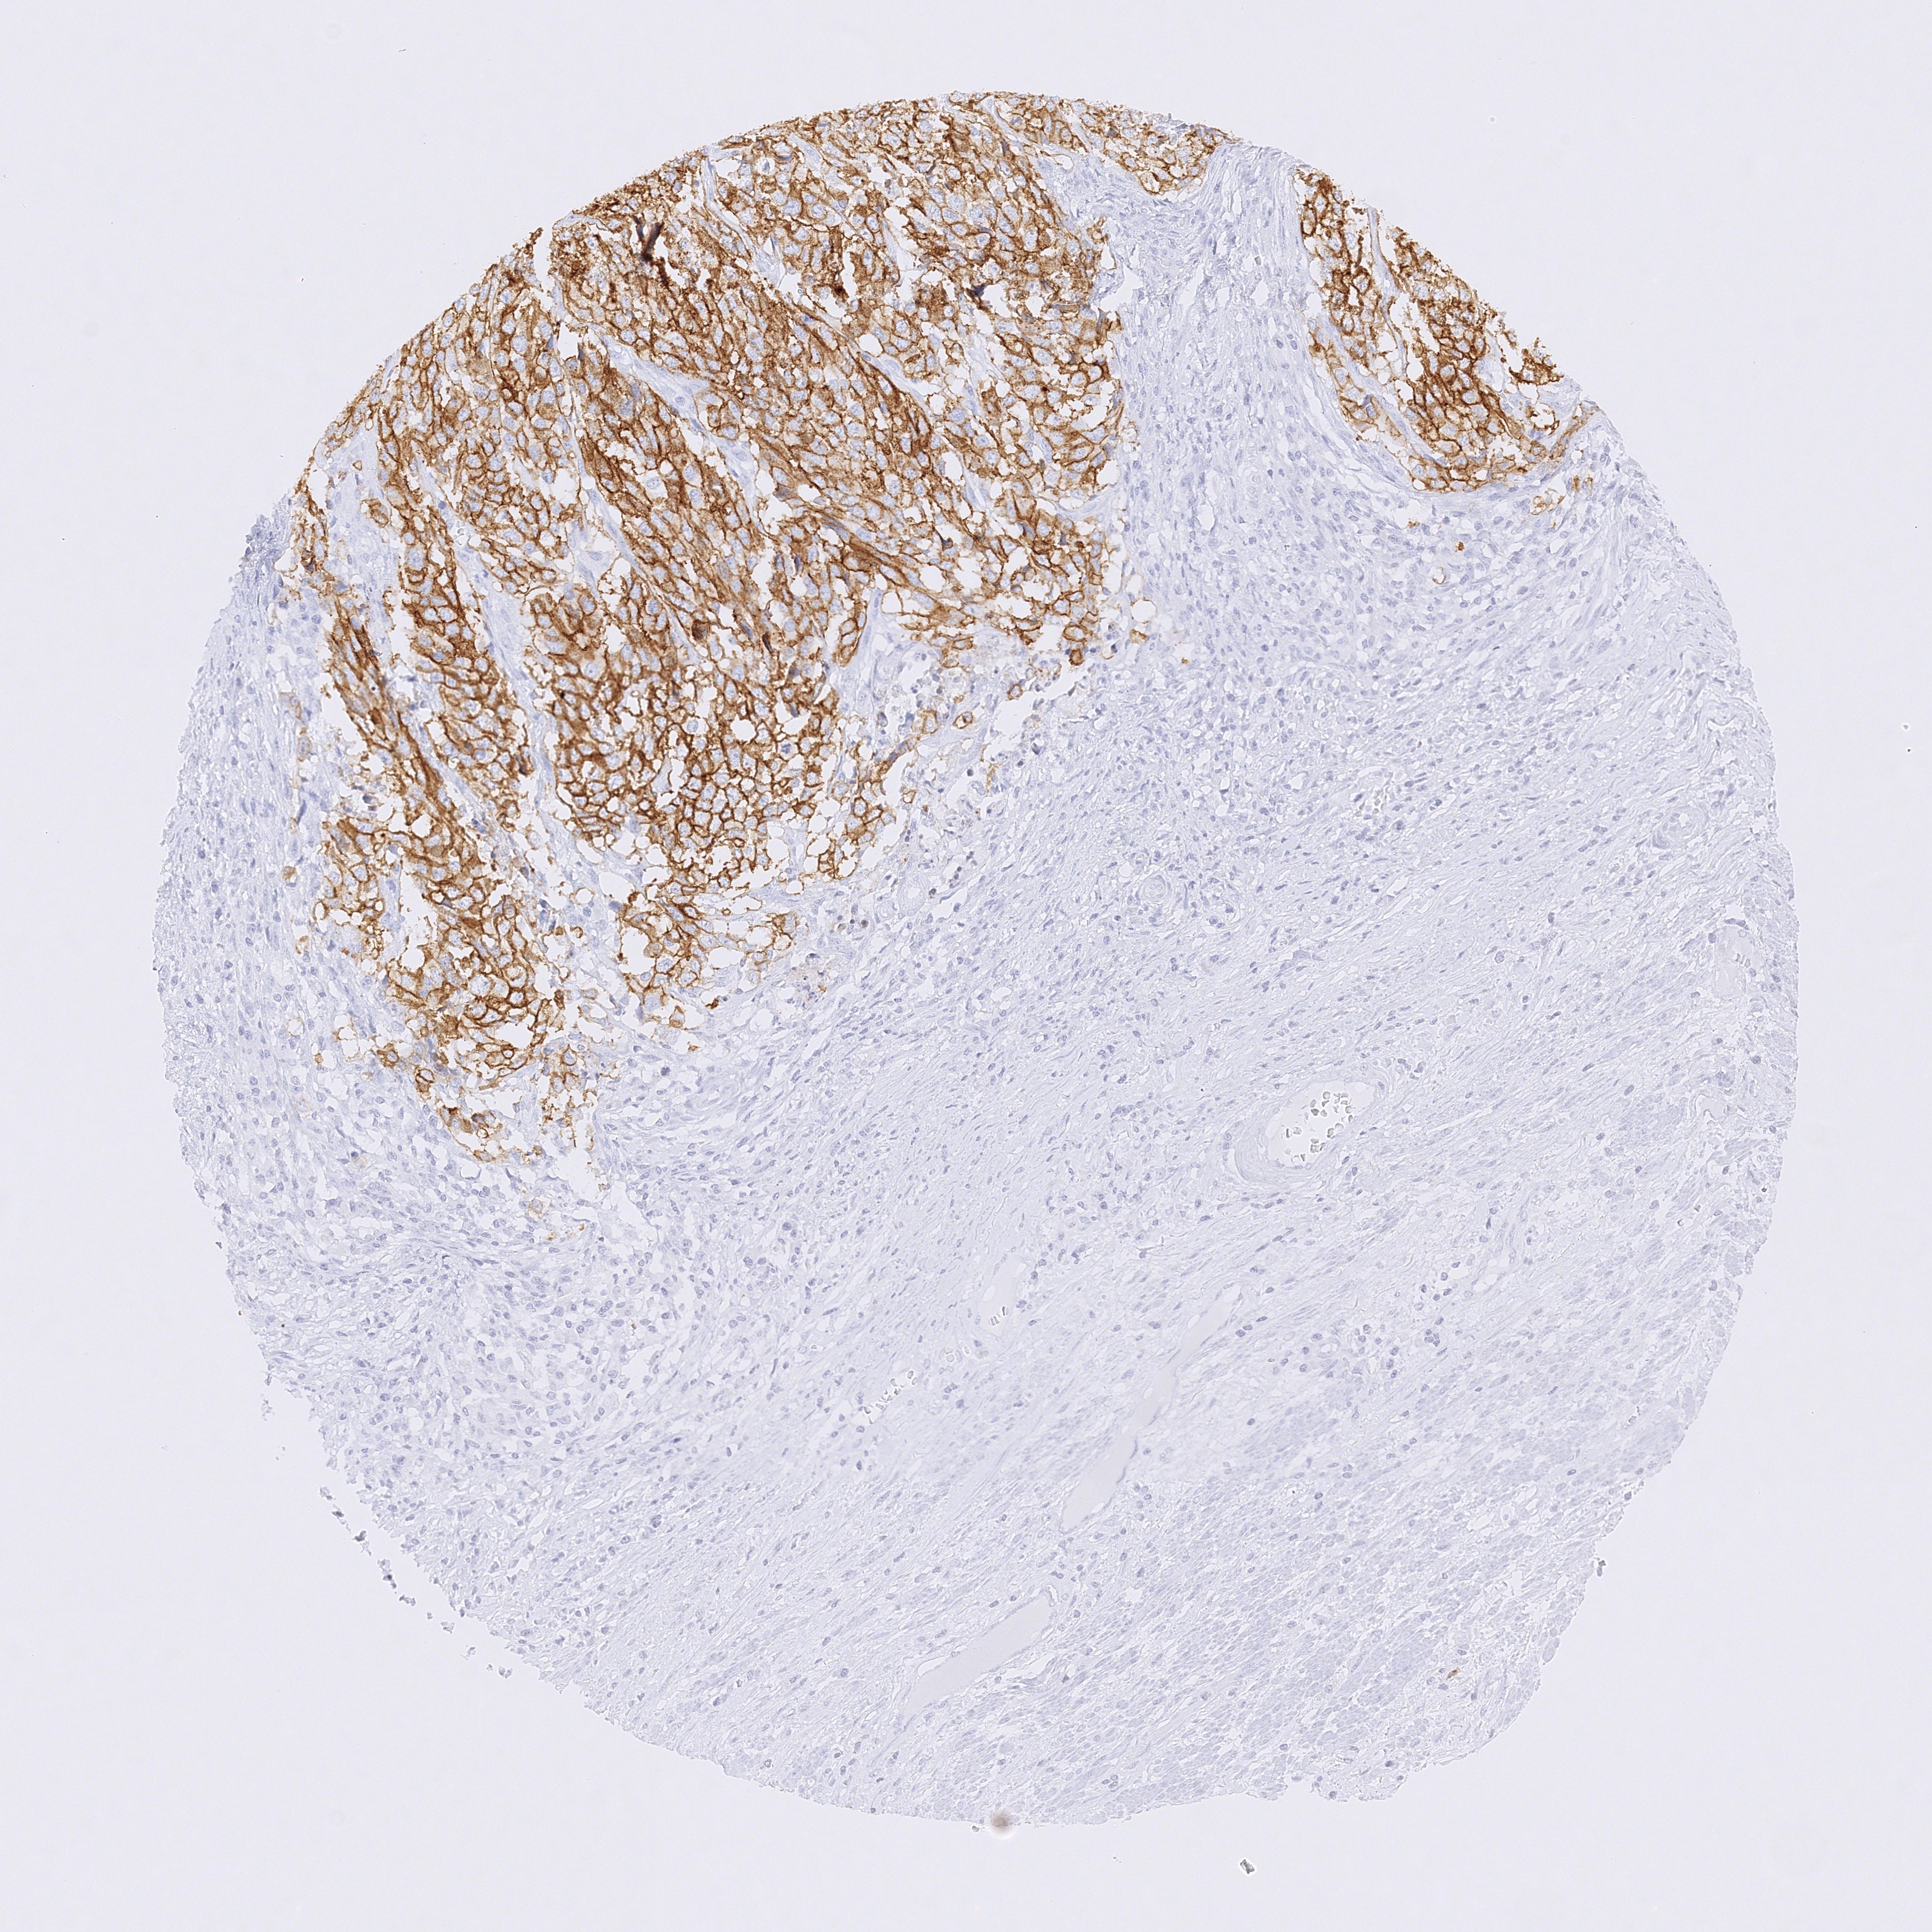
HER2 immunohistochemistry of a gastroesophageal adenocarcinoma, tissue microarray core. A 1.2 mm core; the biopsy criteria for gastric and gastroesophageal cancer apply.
HER2 score: 3+
Interpretation: positive